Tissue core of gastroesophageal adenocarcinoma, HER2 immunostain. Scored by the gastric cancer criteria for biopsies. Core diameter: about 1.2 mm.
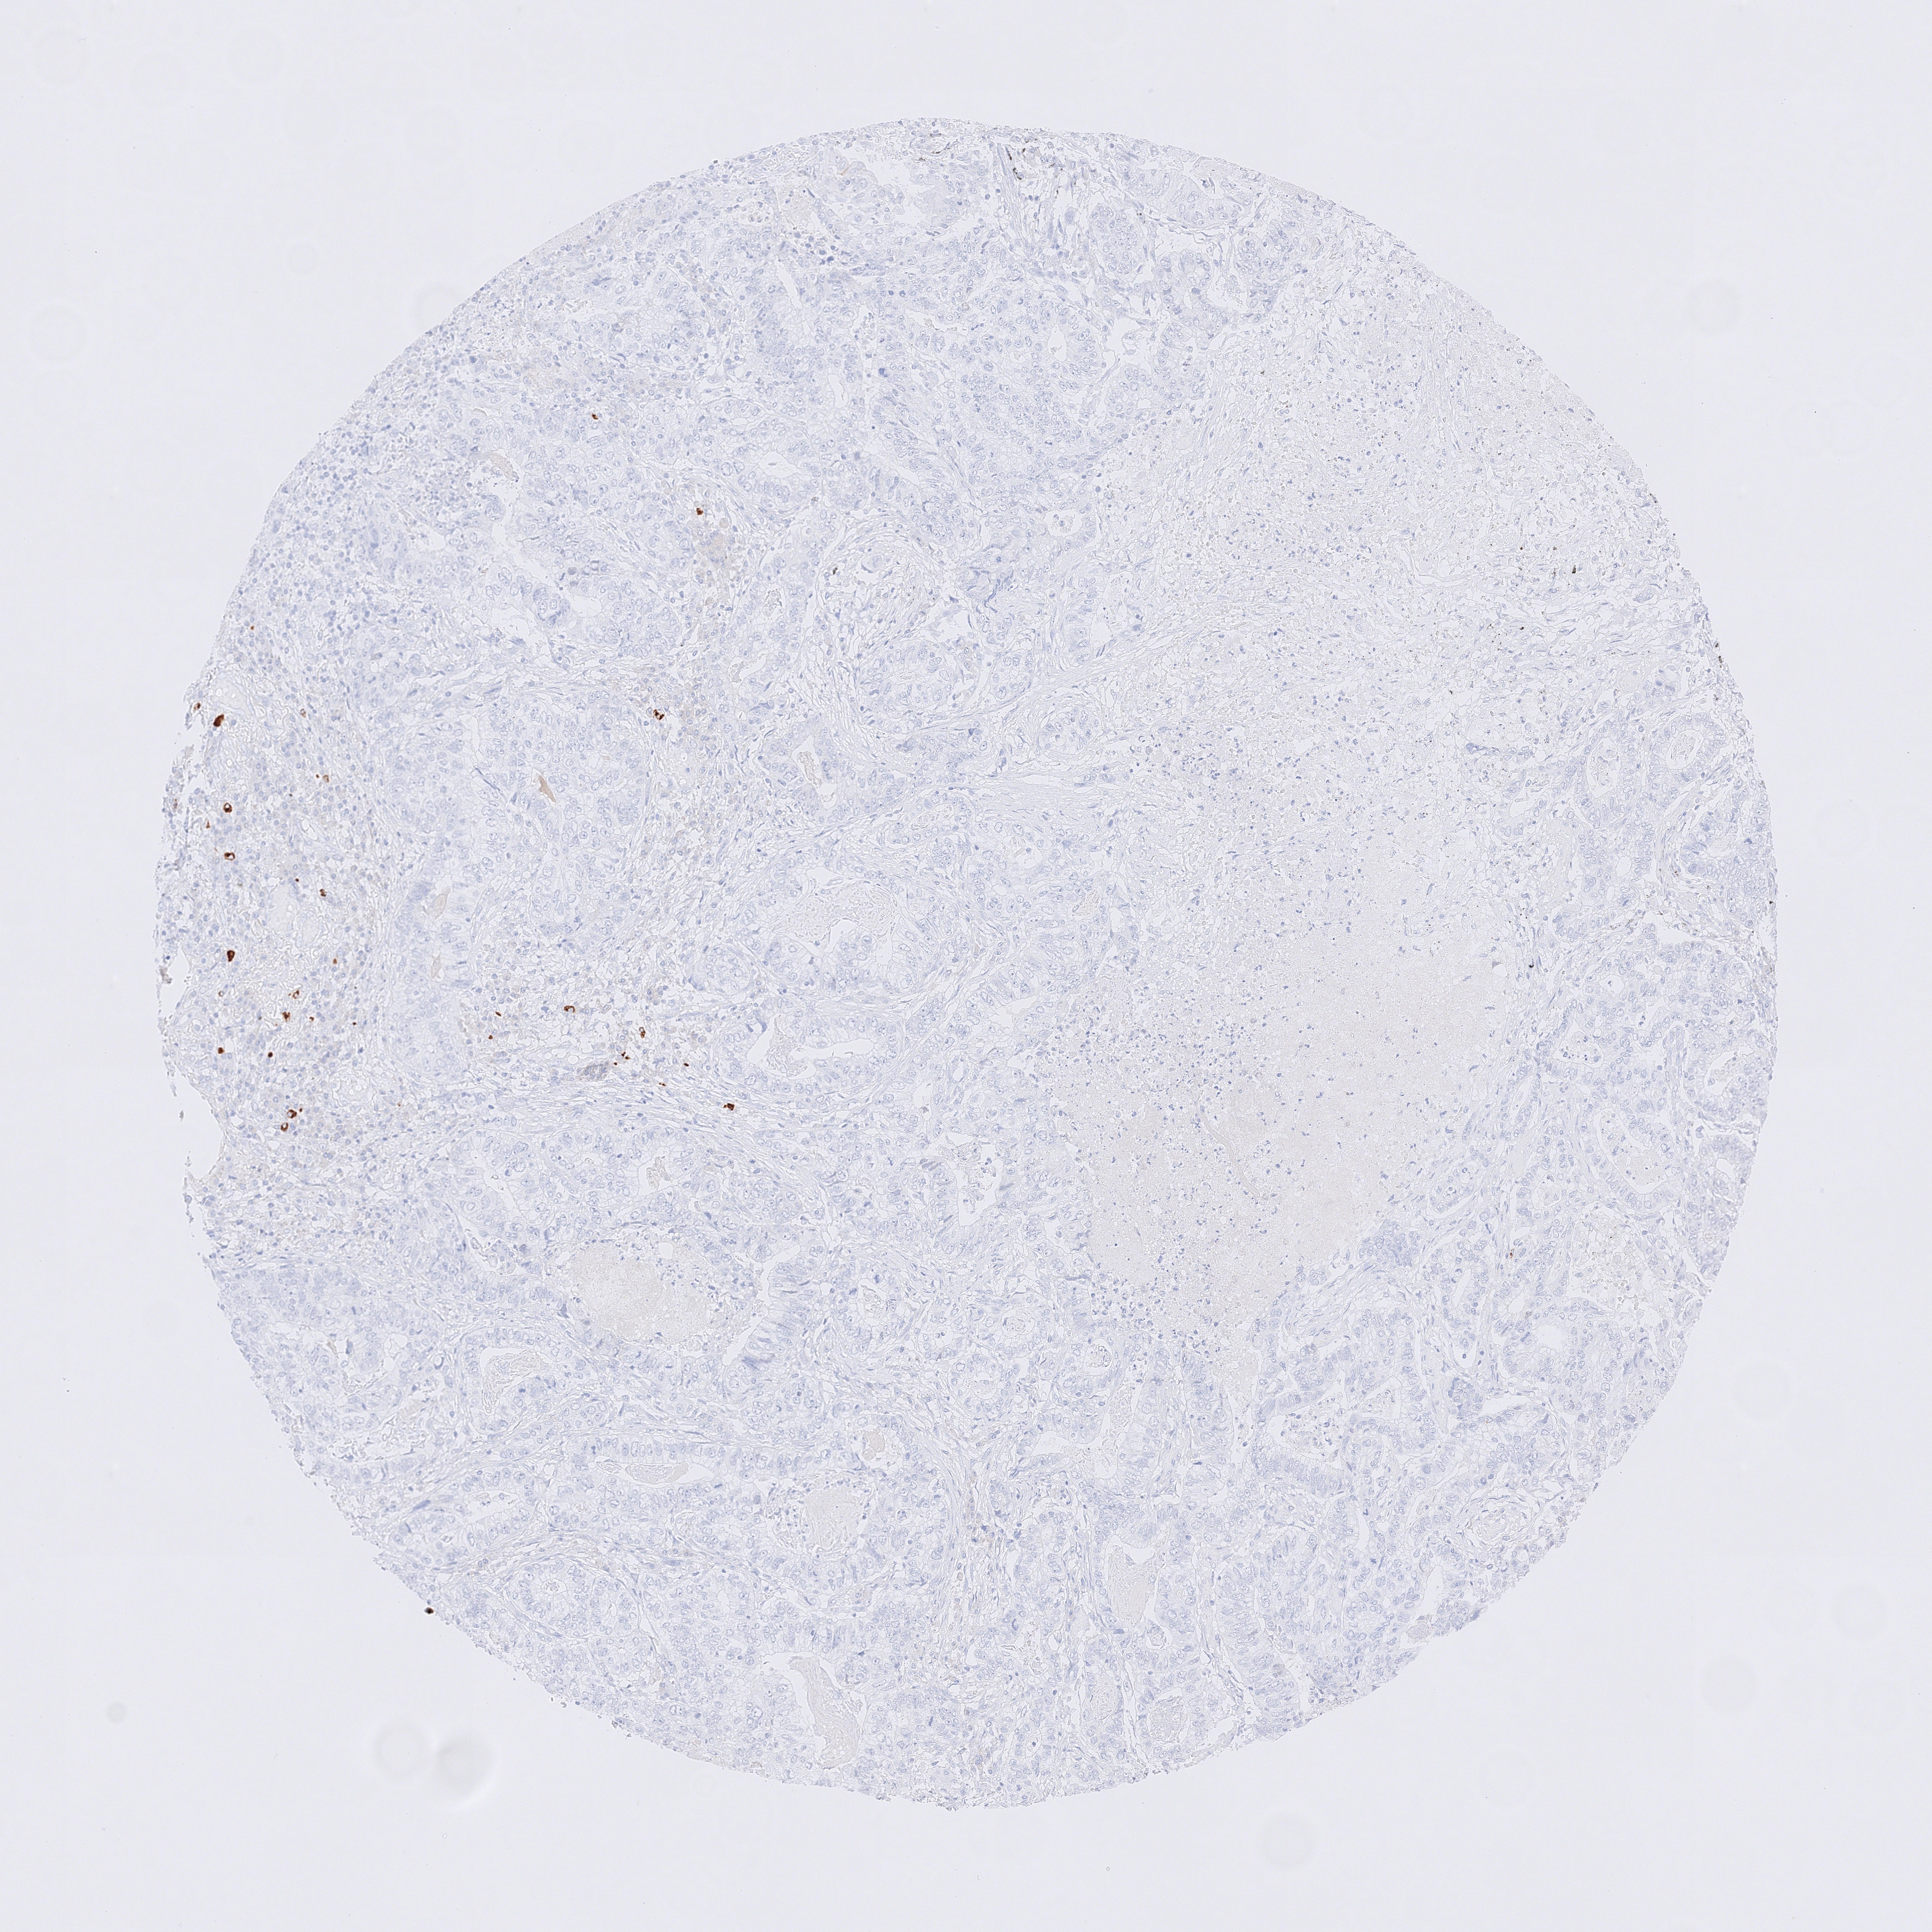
{"her2_status": "negative"}